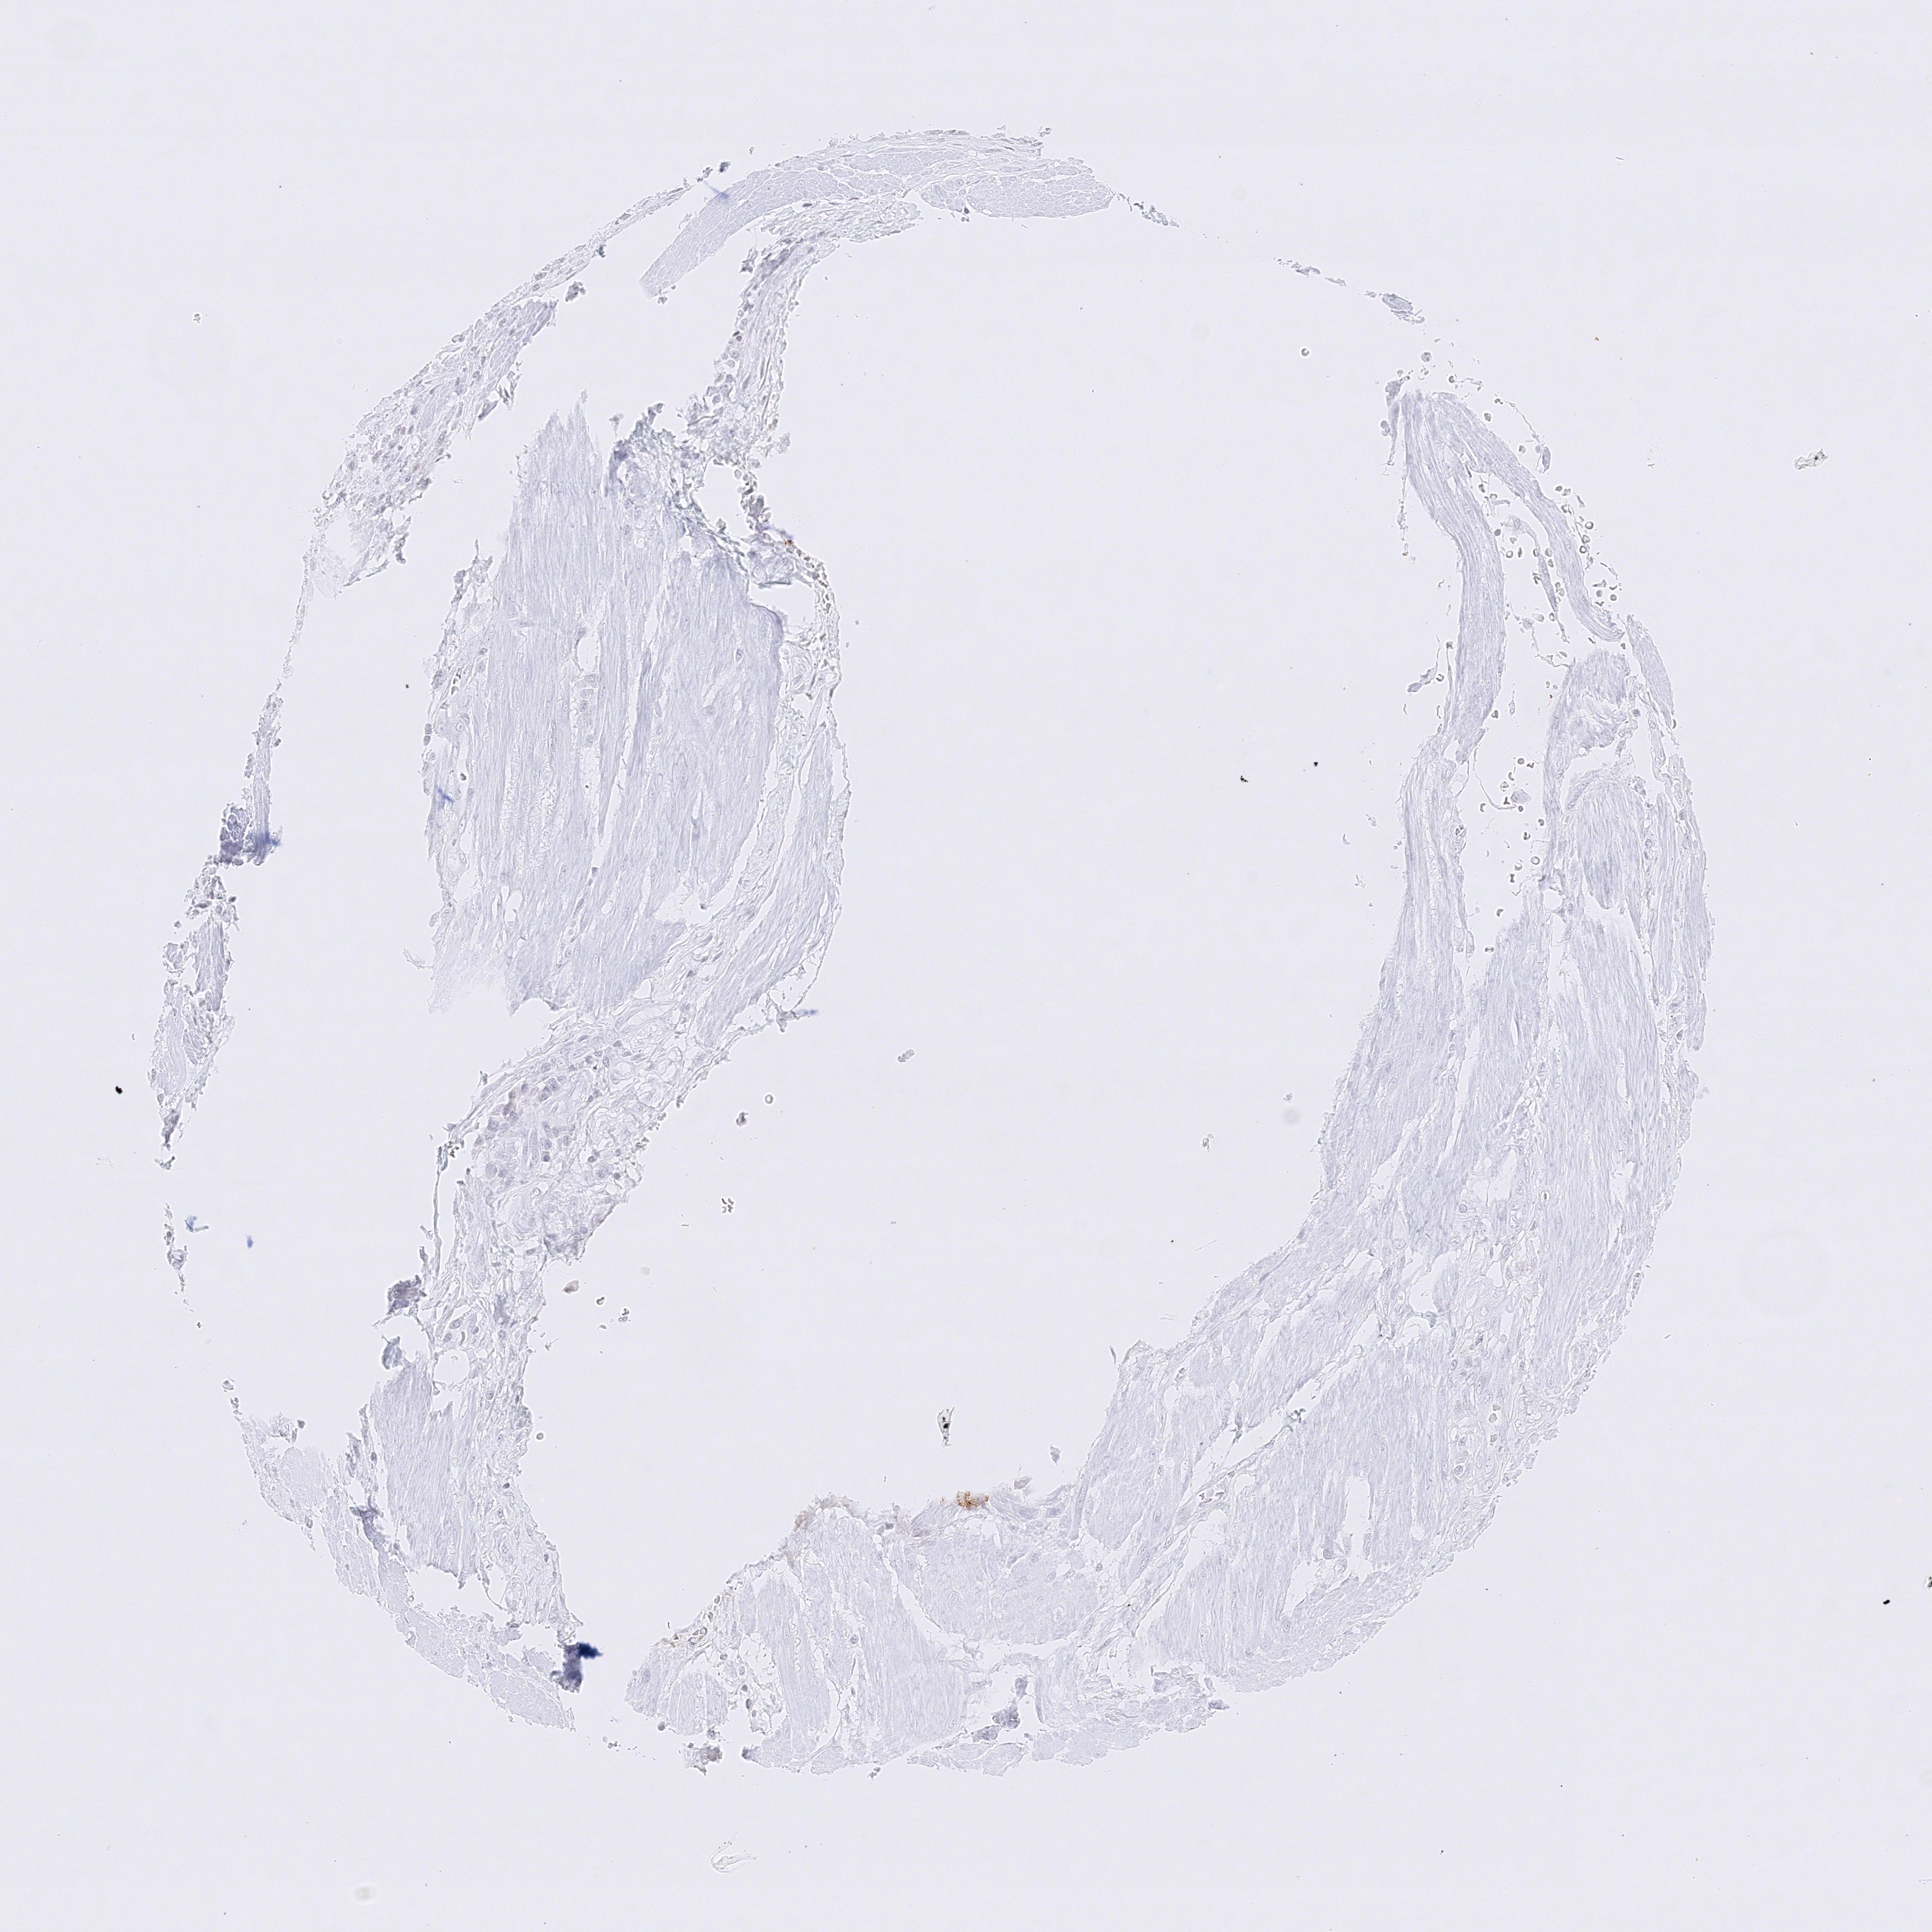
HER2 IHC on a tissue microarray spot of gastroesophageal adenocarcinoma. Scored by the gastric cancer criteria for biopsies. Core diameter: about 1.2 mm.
{"her2_ihc_score": "0", "interpretation": "negative"}